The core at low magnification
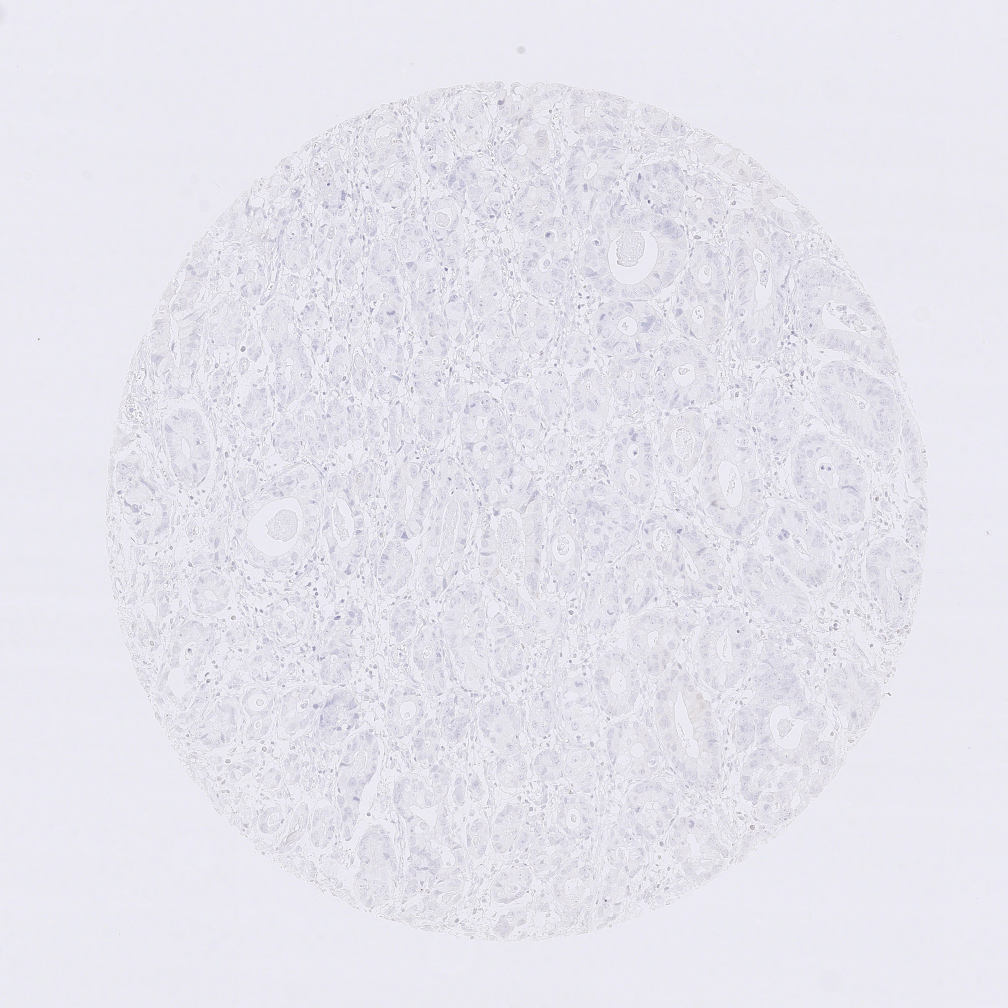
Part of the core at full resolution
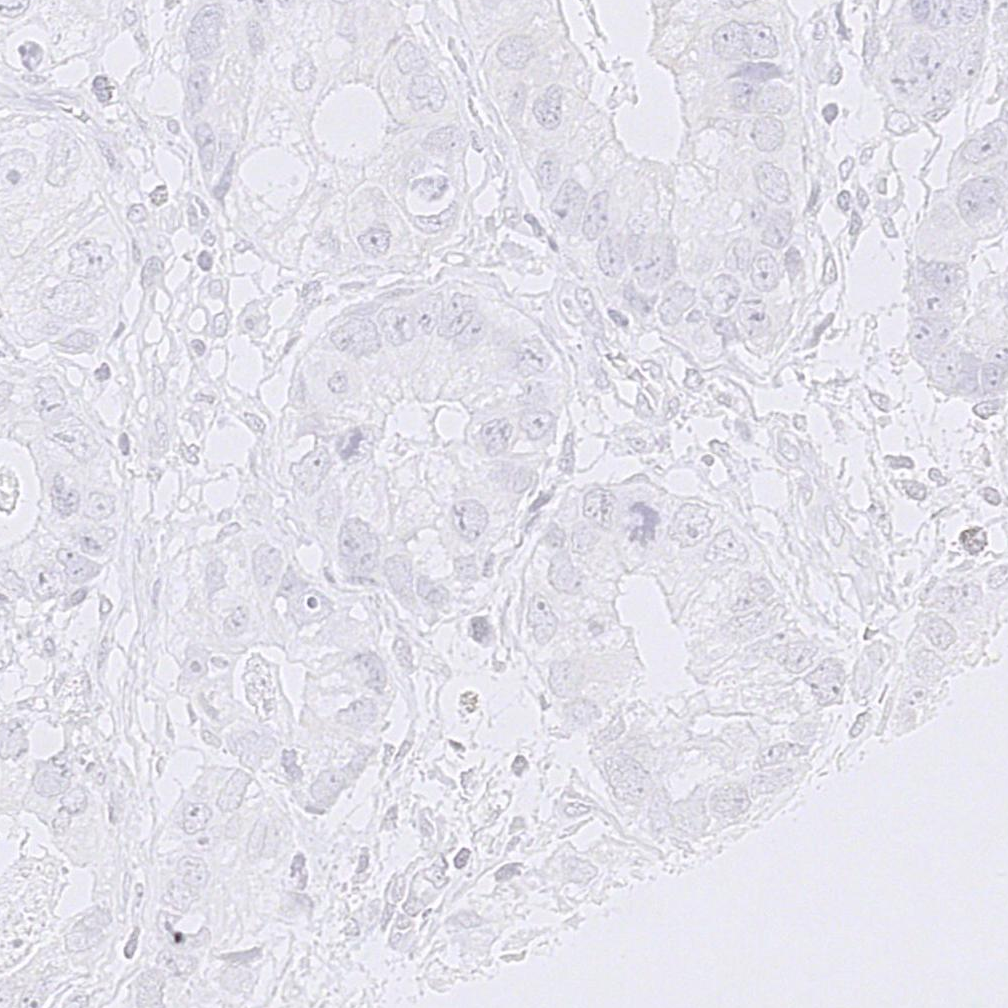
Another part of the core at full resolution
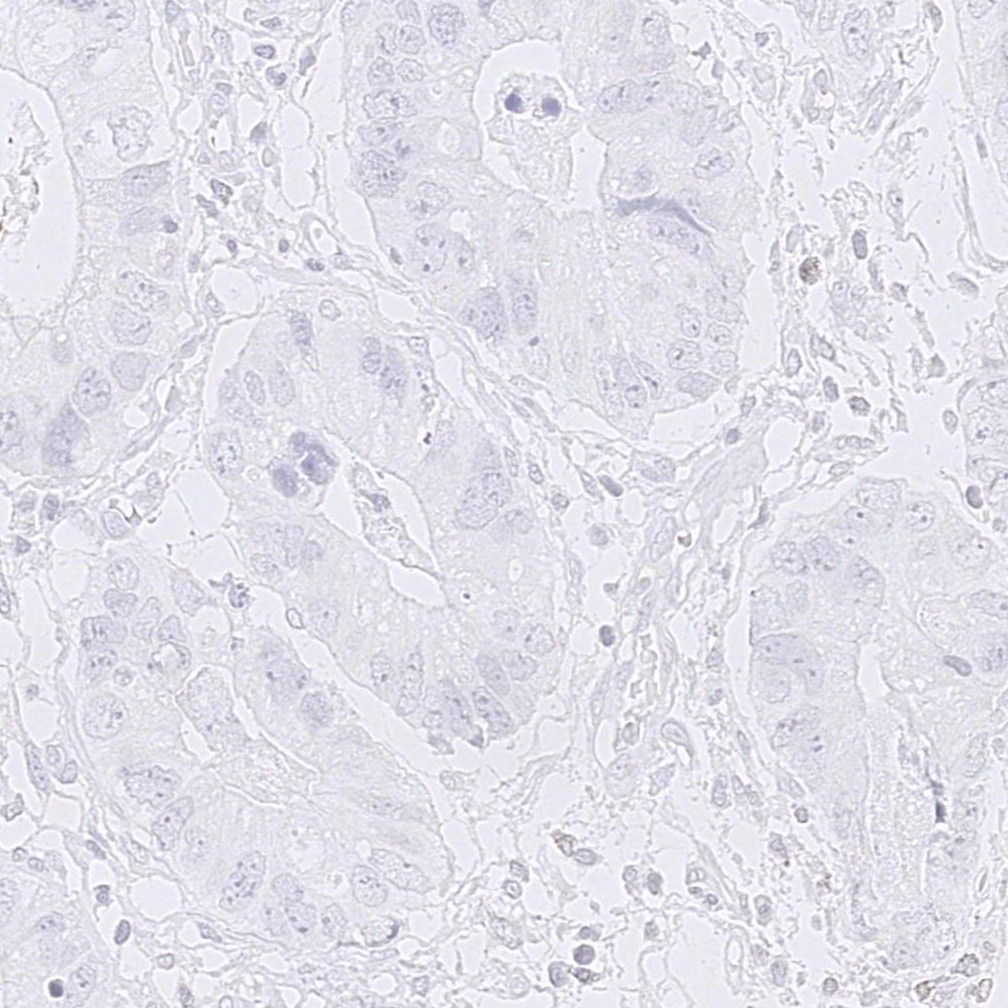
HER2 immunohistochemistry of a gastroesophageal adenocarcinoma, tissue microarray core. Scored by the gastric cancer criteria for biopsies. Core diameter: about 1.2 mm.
HER2 IHC score: 0
Interpretation: negative